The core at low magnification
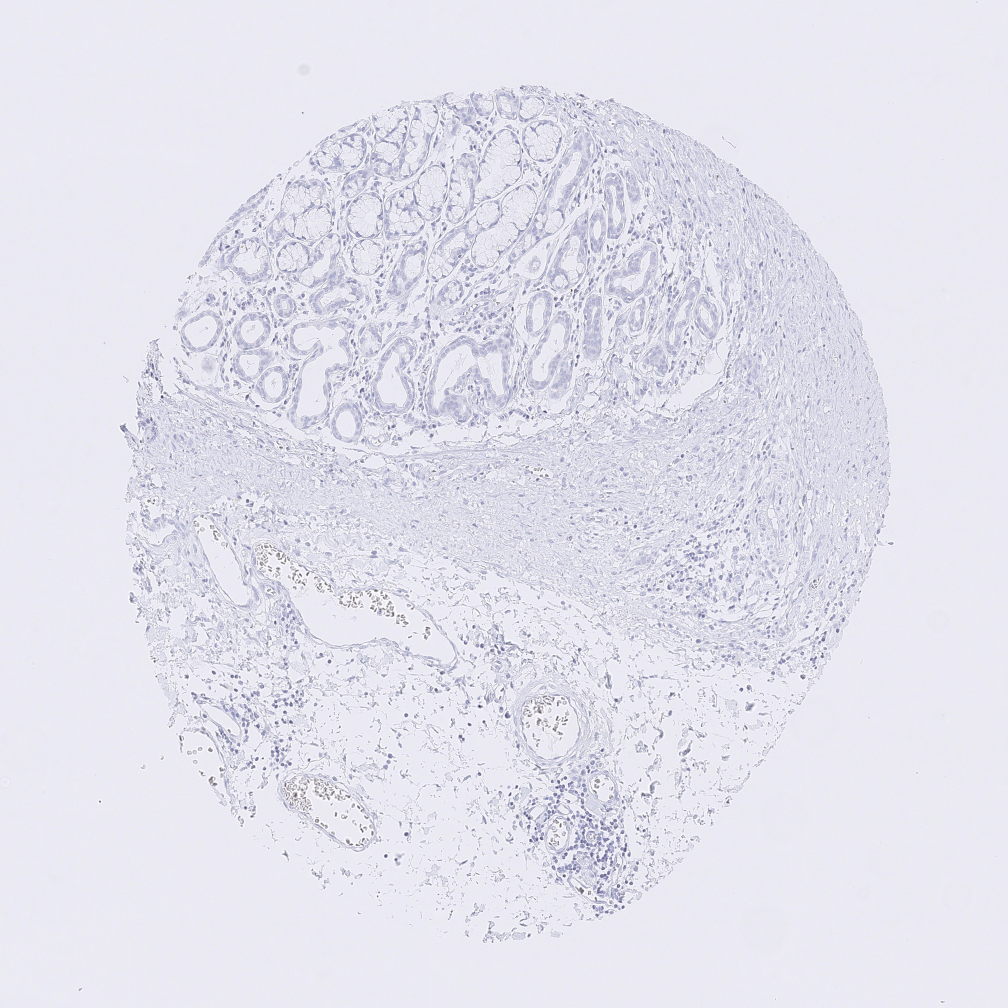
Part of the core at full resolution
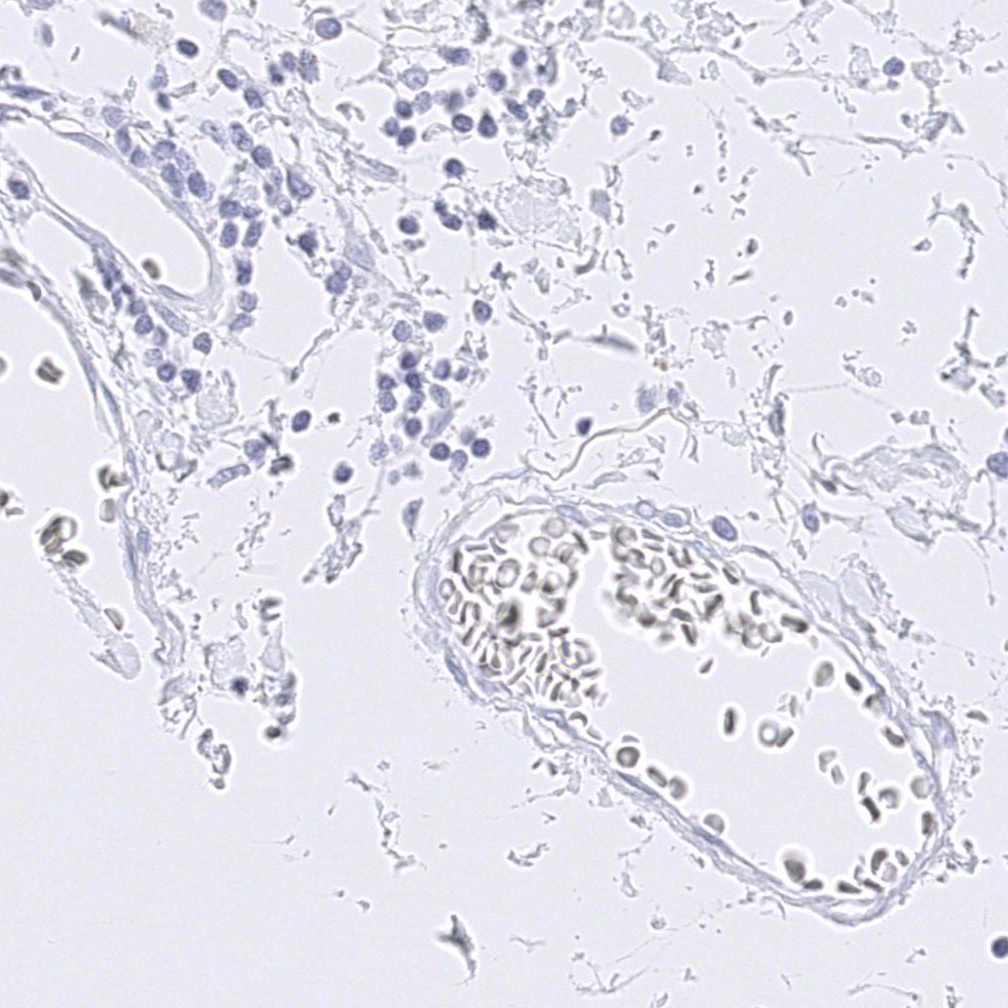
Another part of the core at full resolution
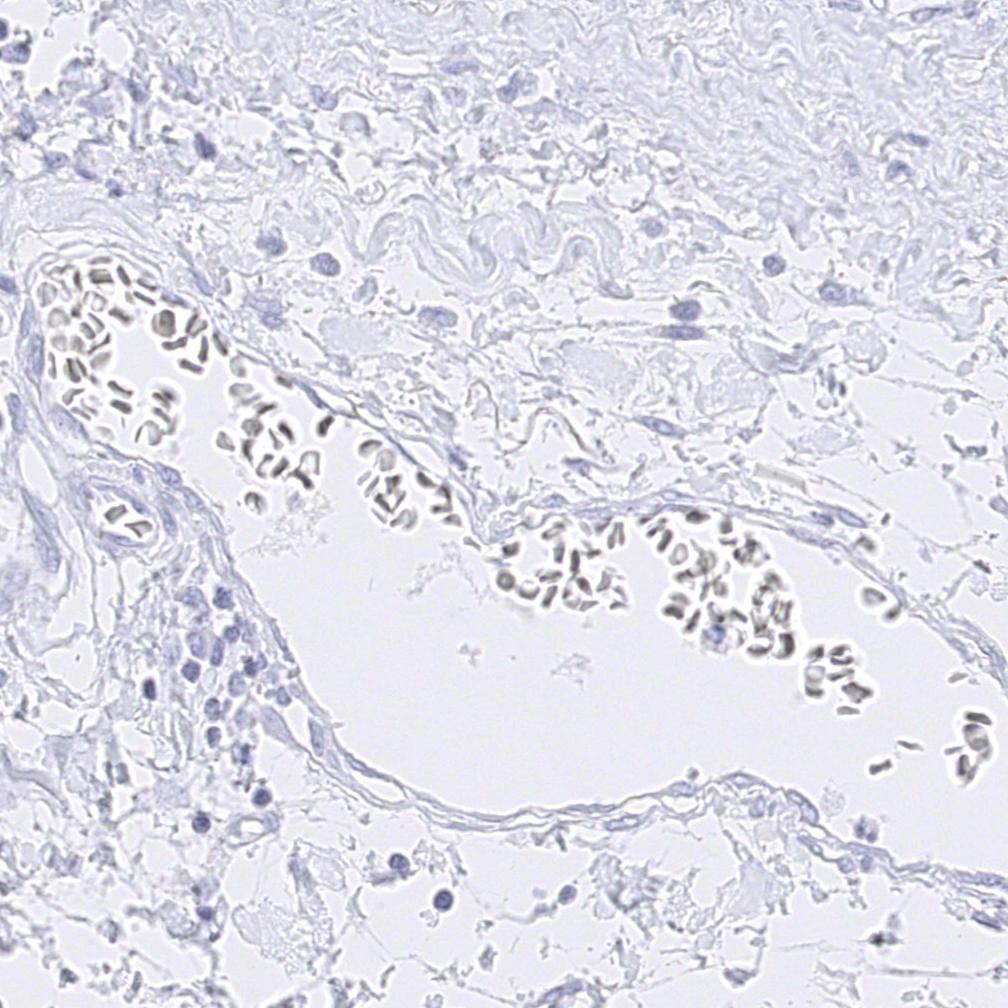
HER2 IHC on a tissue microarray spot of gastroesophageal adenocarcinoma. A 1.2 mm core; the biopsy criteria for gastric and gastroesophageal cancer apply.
HER2 score: 0
Interpretation: negative